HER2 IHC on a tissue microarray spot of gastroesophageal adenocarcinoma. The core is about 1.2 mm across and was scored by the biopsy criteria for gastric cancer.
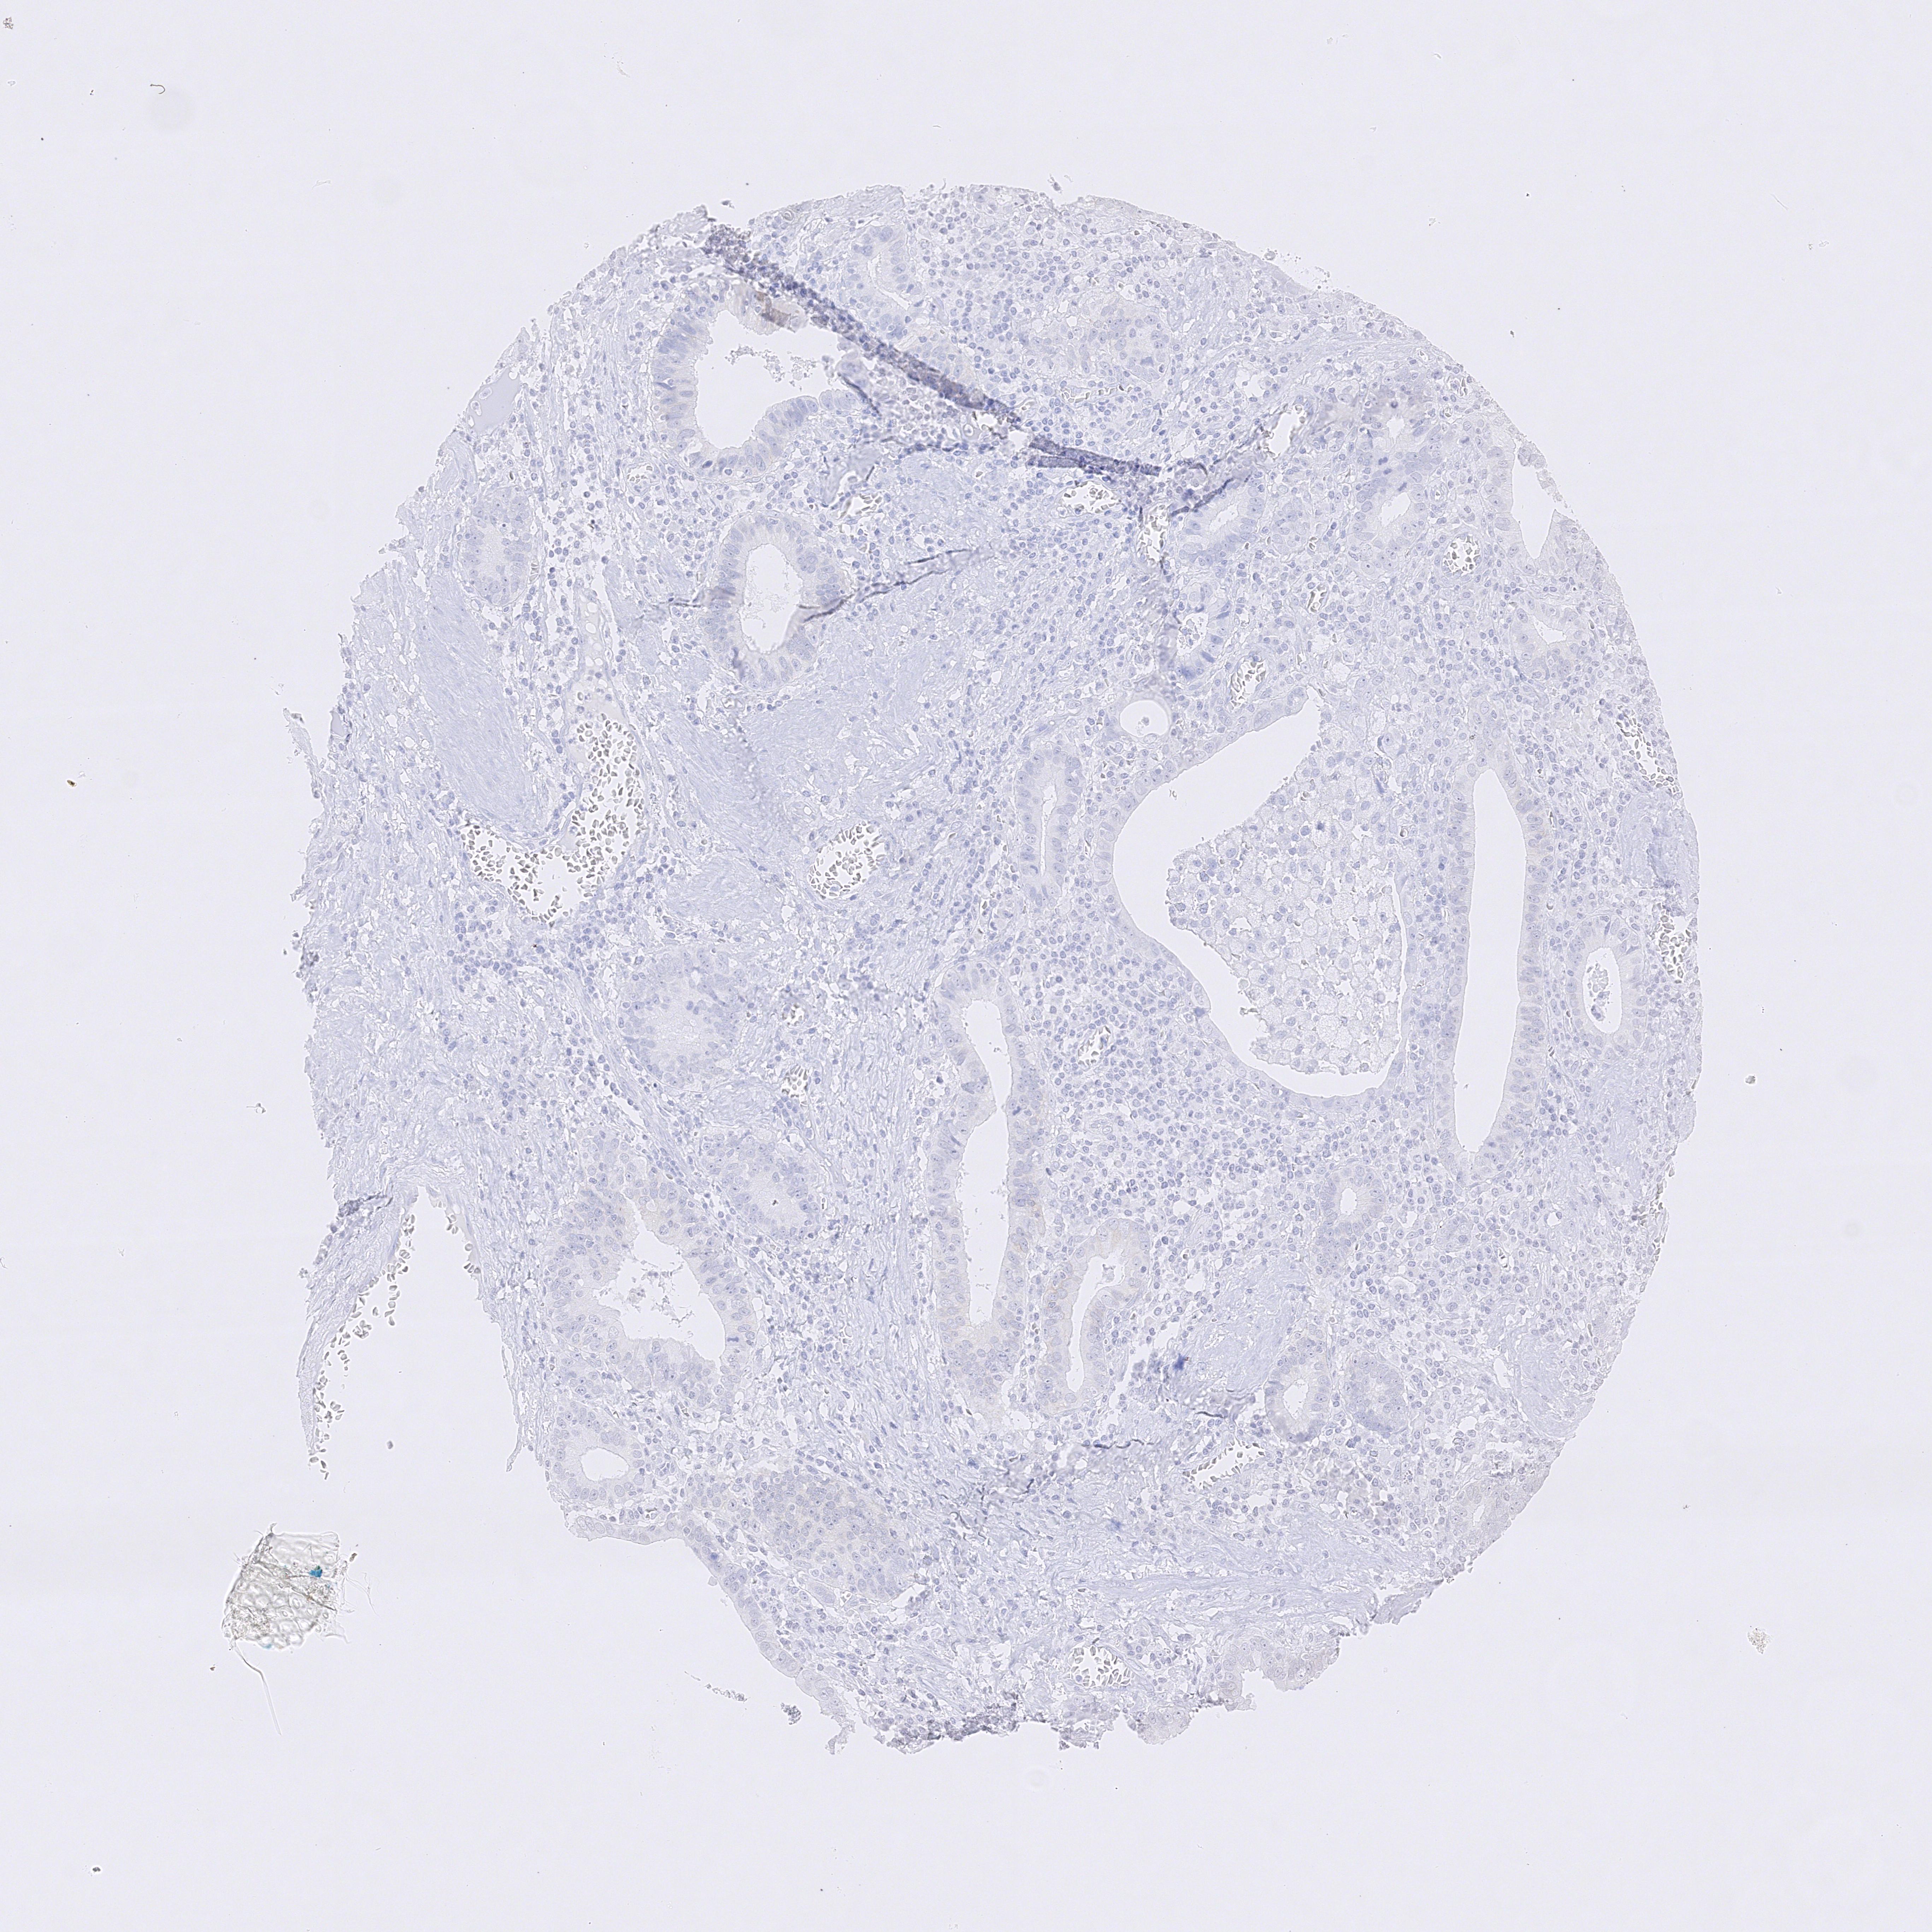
{"her2_ihc_score": "0", "interpretation": "negative"}